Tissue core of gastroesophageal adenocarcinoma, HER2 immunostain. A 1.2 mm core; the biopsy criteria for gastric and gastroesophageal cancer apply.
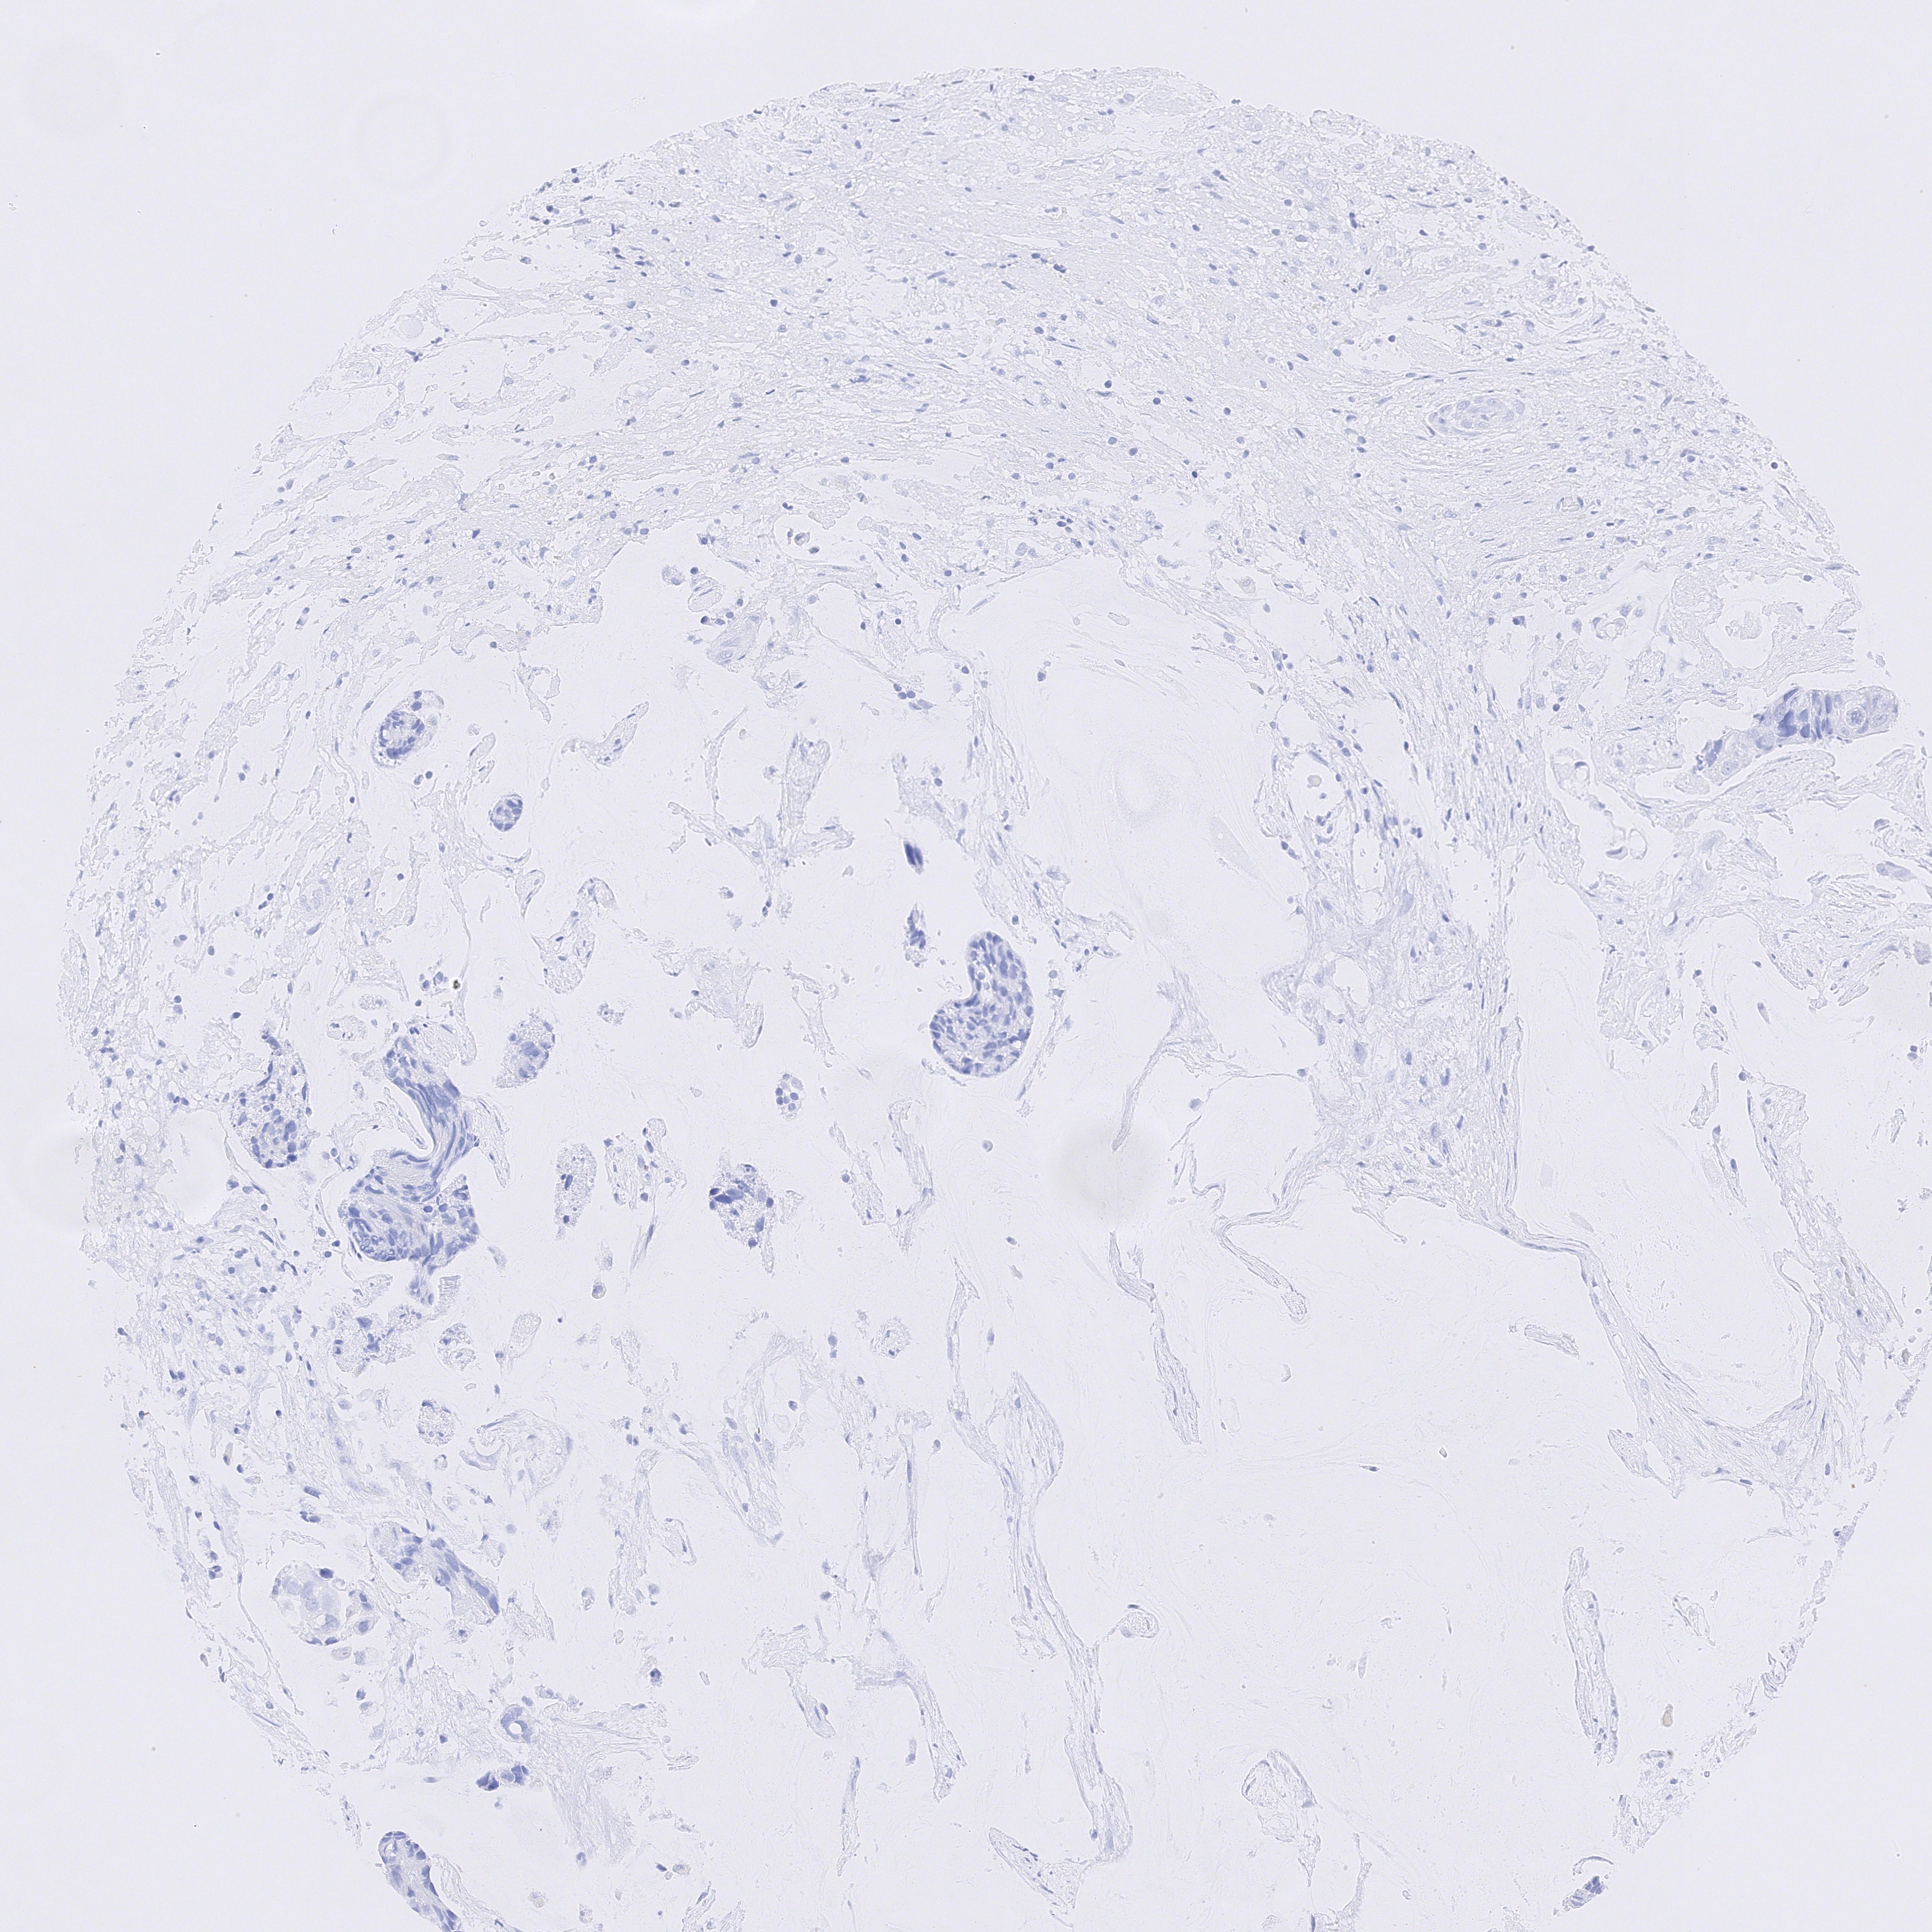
IHC score: 0
Interpretation: negative